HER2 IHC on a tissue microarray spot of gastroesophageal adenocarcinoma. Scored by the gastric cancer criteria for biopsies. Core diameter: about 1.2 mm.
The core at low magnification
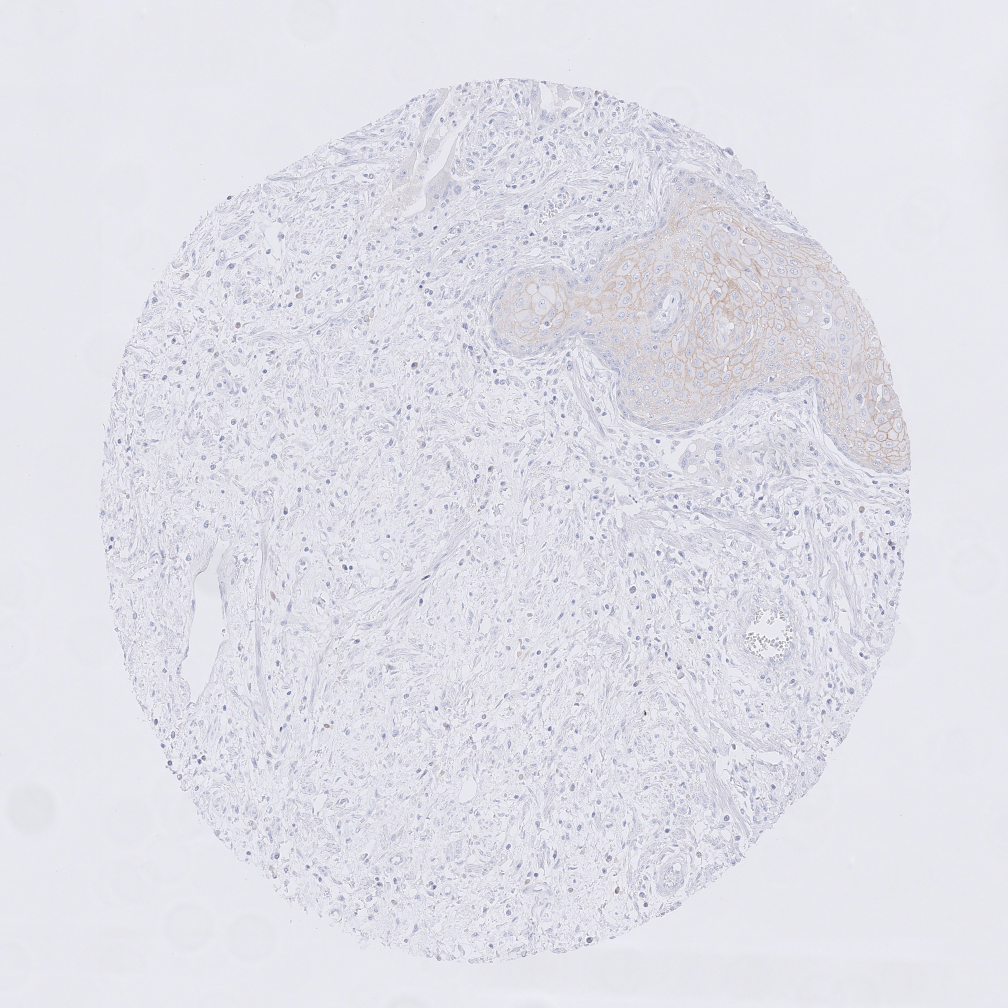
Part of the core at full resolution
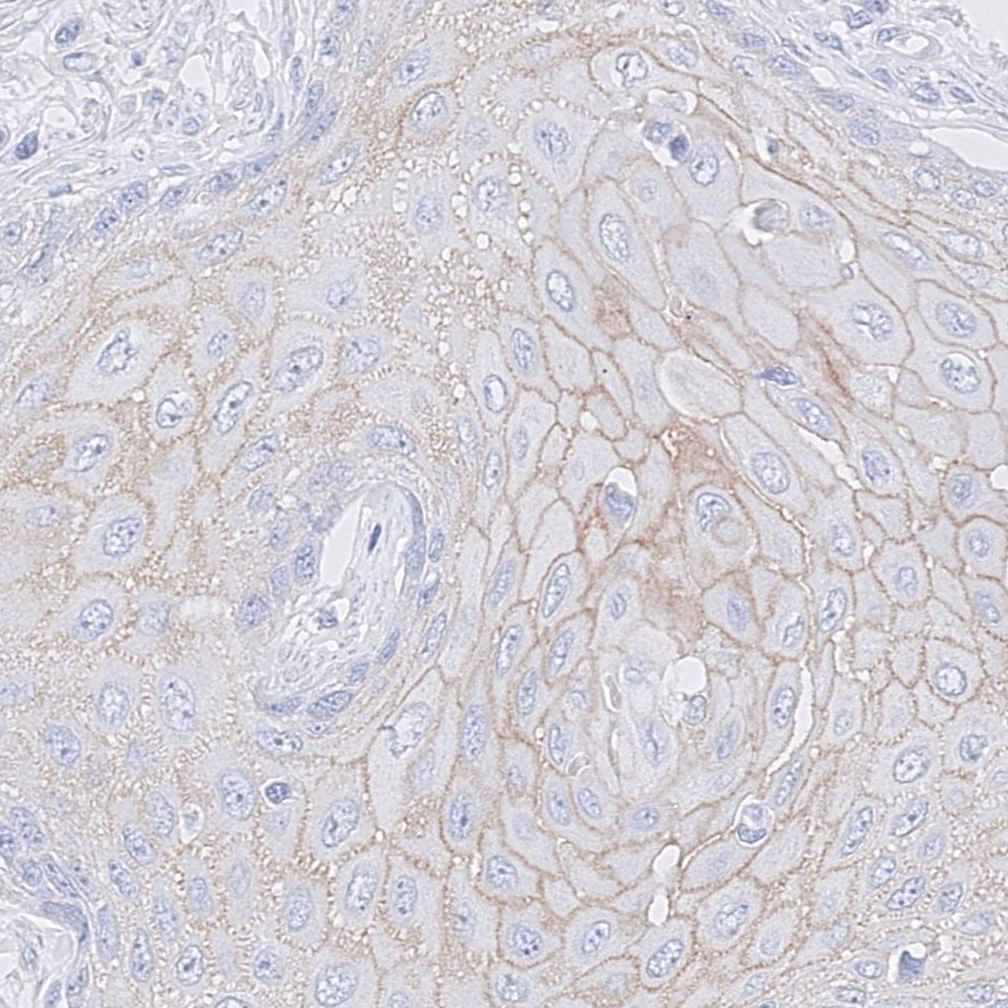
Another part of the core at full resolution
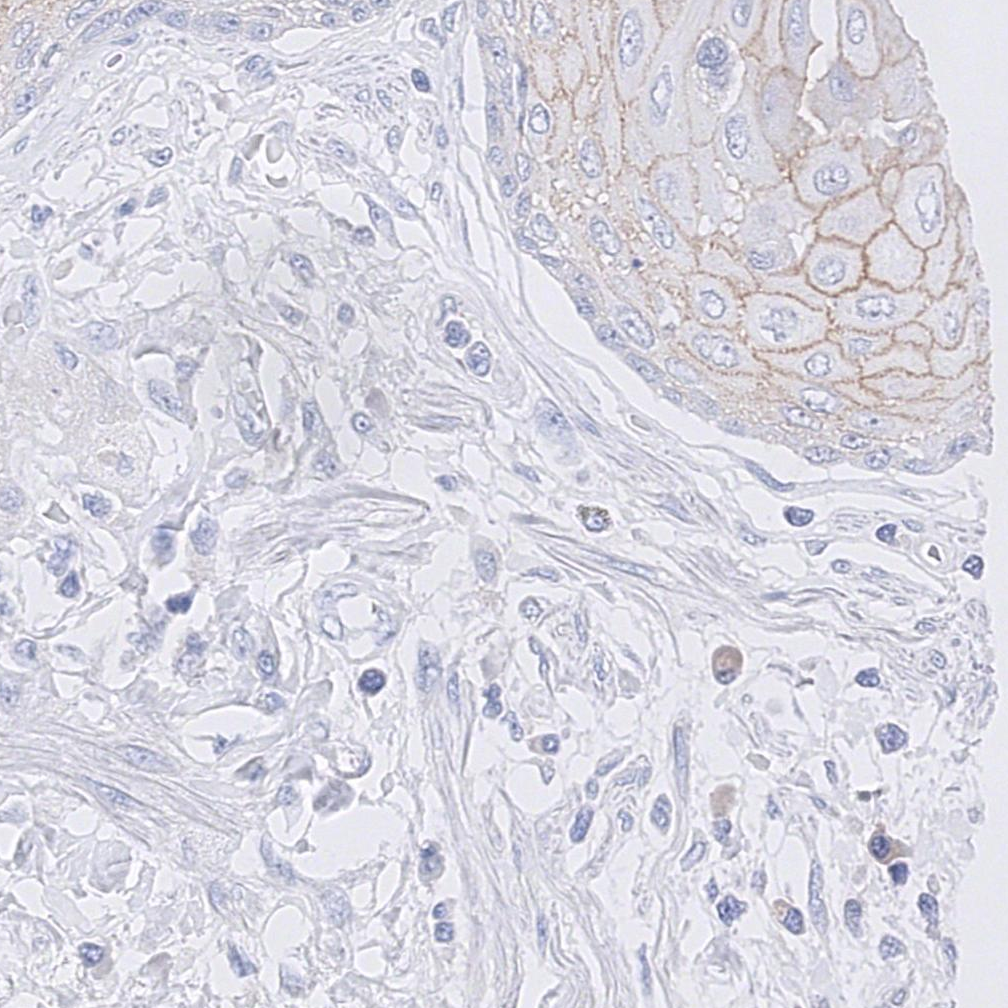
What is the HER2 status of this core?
This core's HER2 status is negative.